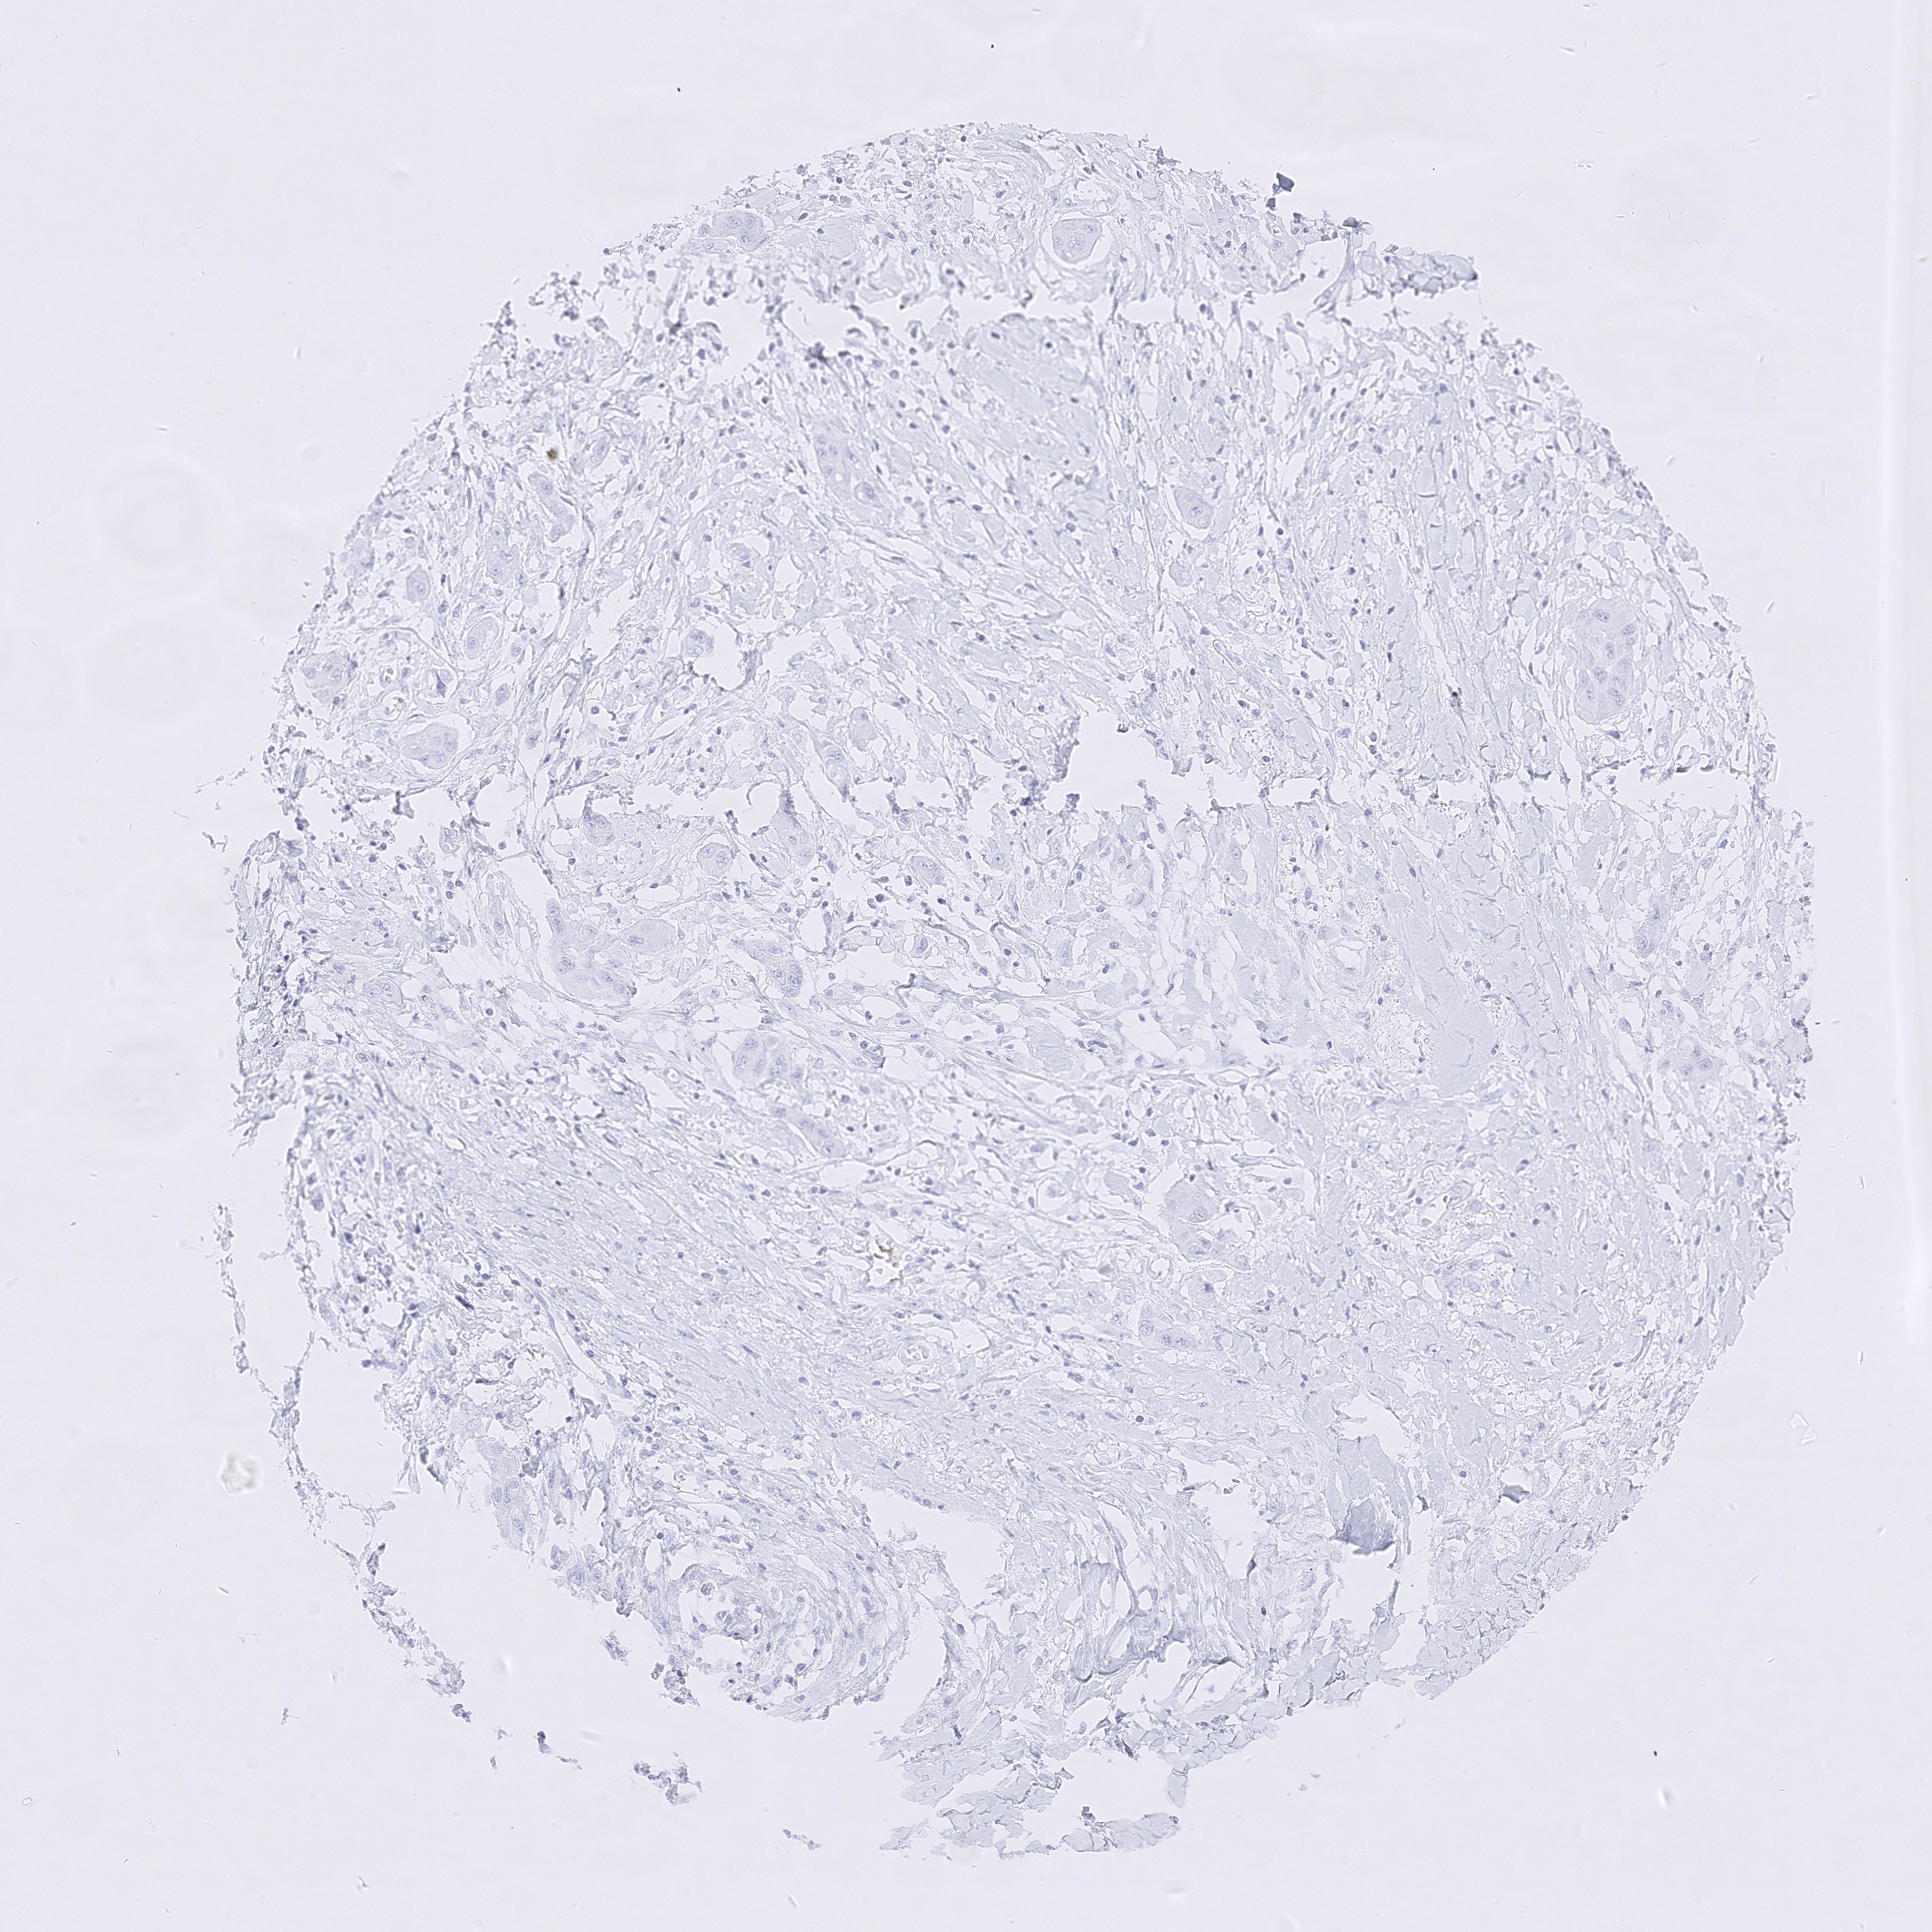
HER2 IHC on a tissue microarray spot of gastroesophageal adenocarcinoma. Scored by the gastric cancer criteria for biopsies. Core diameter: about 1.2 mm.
HER2 IHC score 0, defined as no membrane staining, or staining in fewer than 5 tumor cells. The result is negative.